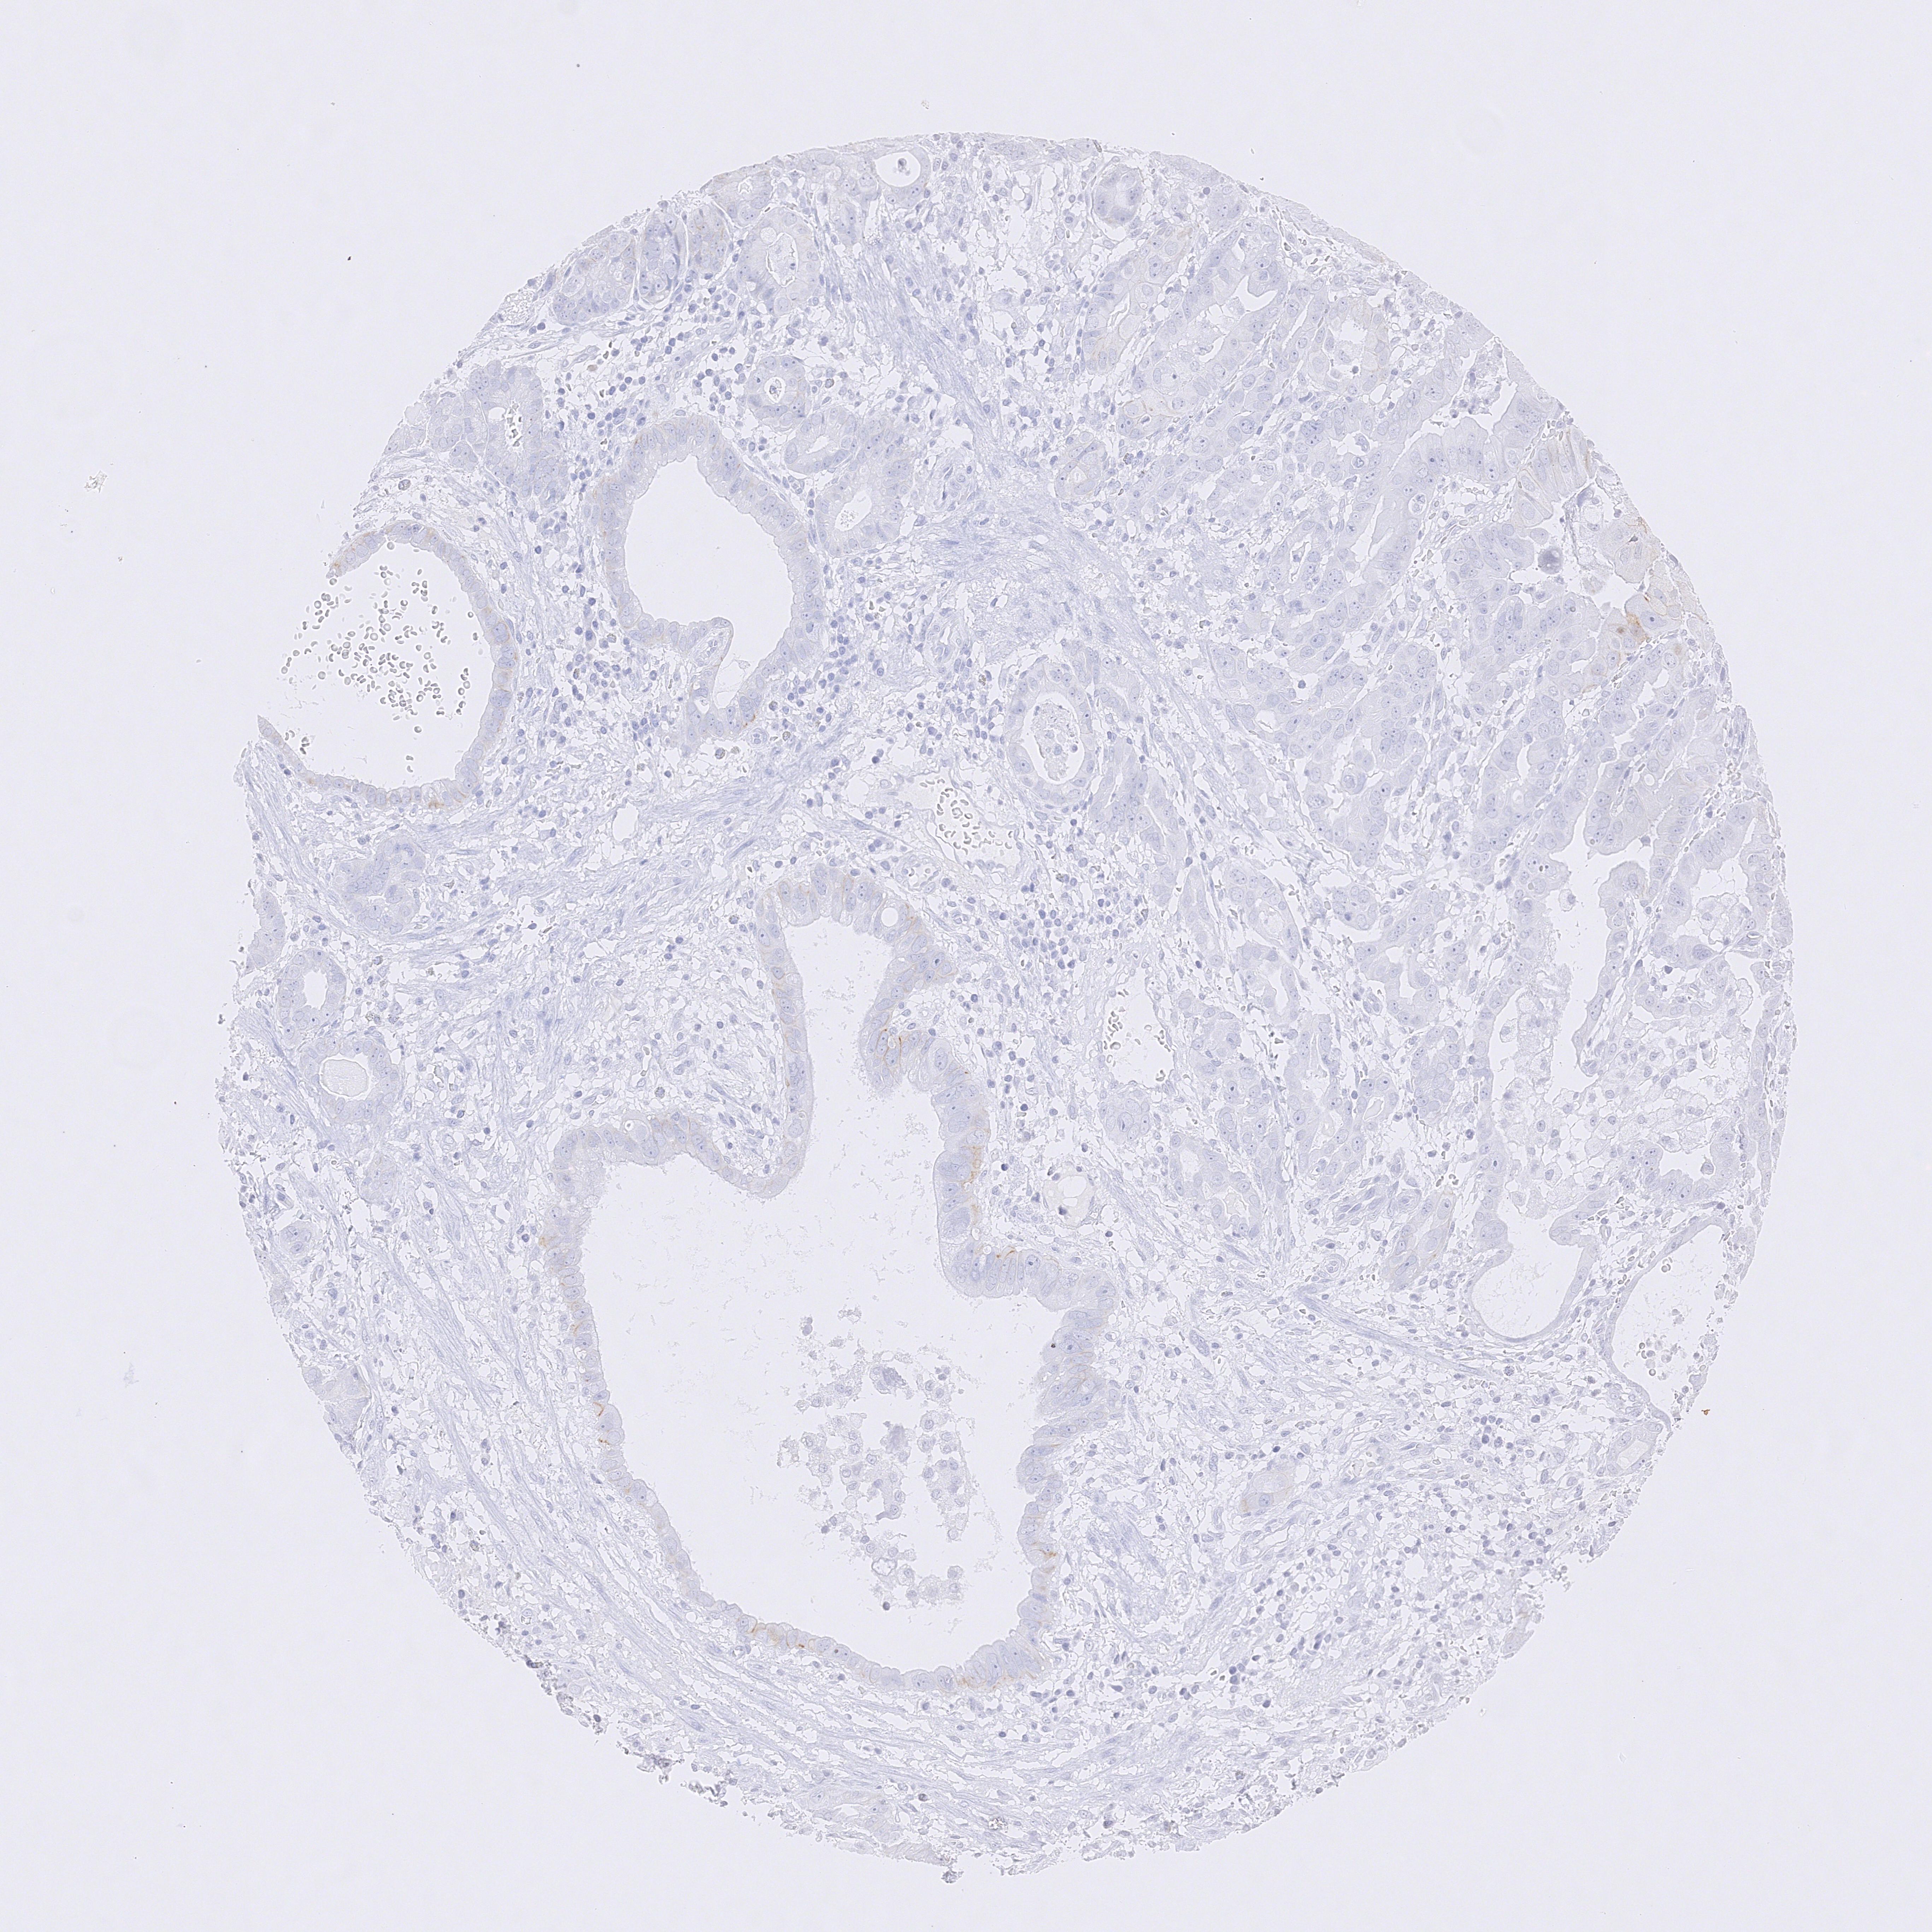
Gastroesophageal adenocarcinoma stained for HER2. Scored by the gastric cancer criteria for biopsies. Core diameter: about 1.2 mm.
HER2 score: 0
Interpretation: negative